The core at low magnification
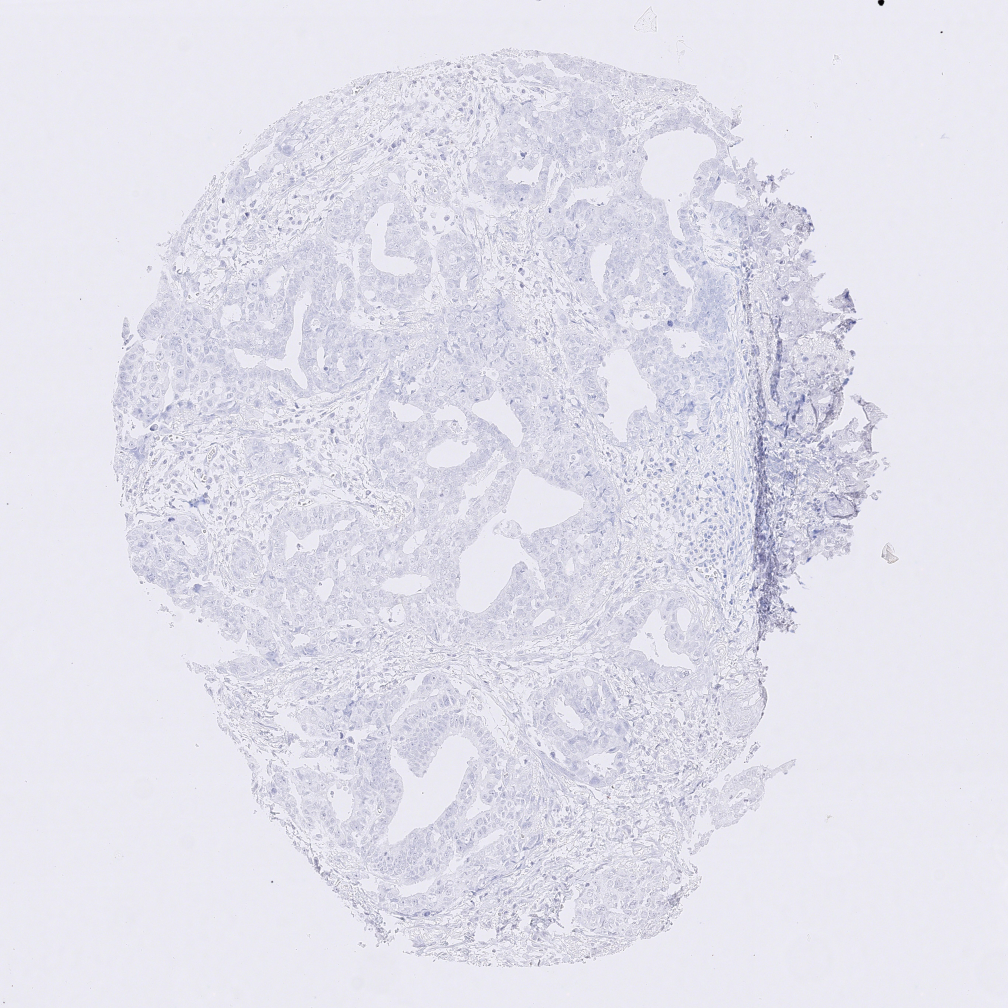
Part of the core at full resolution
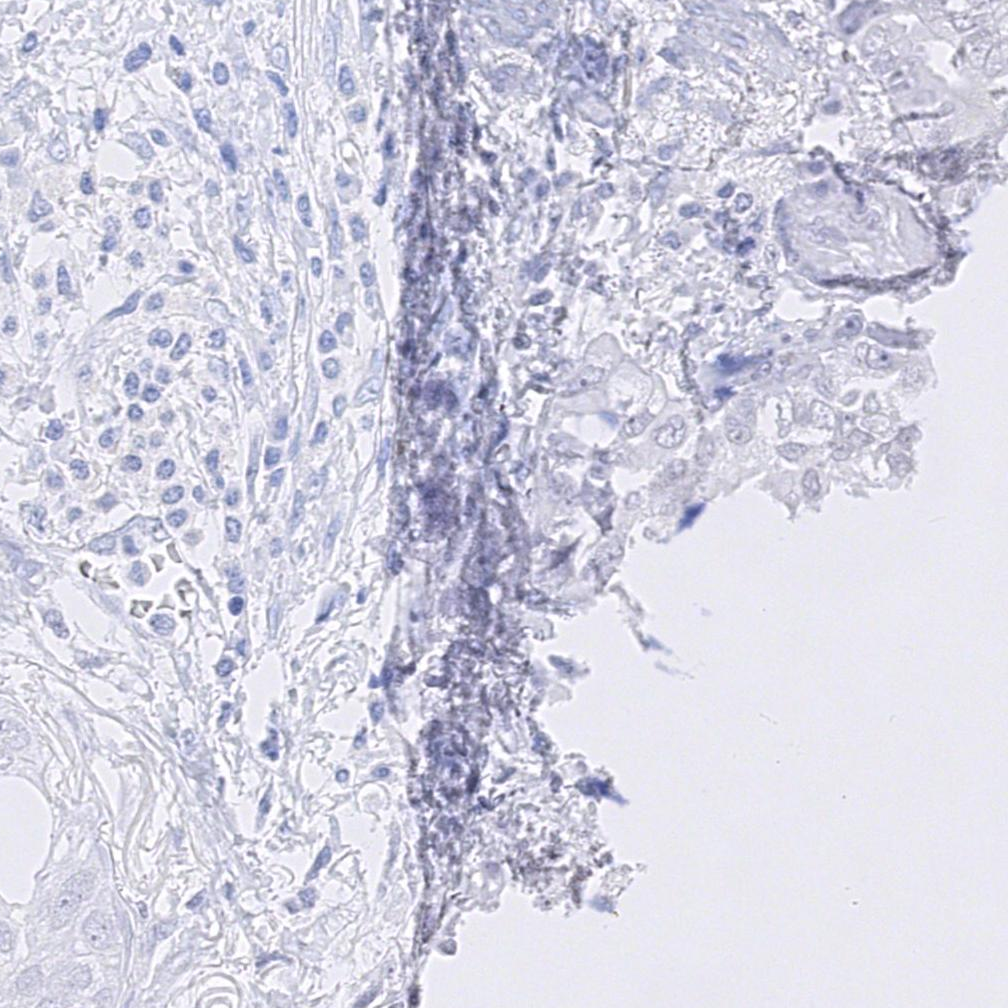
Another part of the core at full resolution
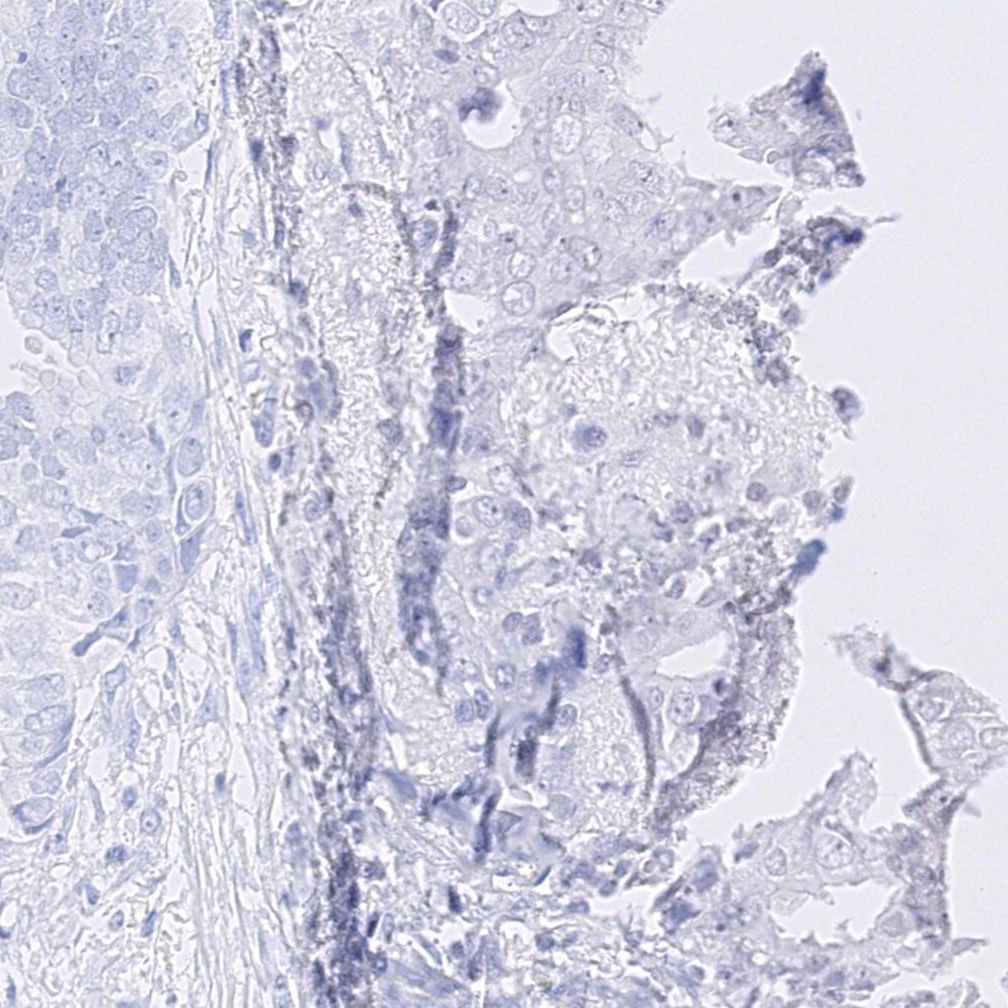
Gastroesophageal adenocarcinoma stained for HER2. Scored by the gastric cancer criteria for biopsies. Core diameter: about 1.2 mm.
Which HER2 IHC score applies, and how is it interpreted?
IHC score: 0 (negative).